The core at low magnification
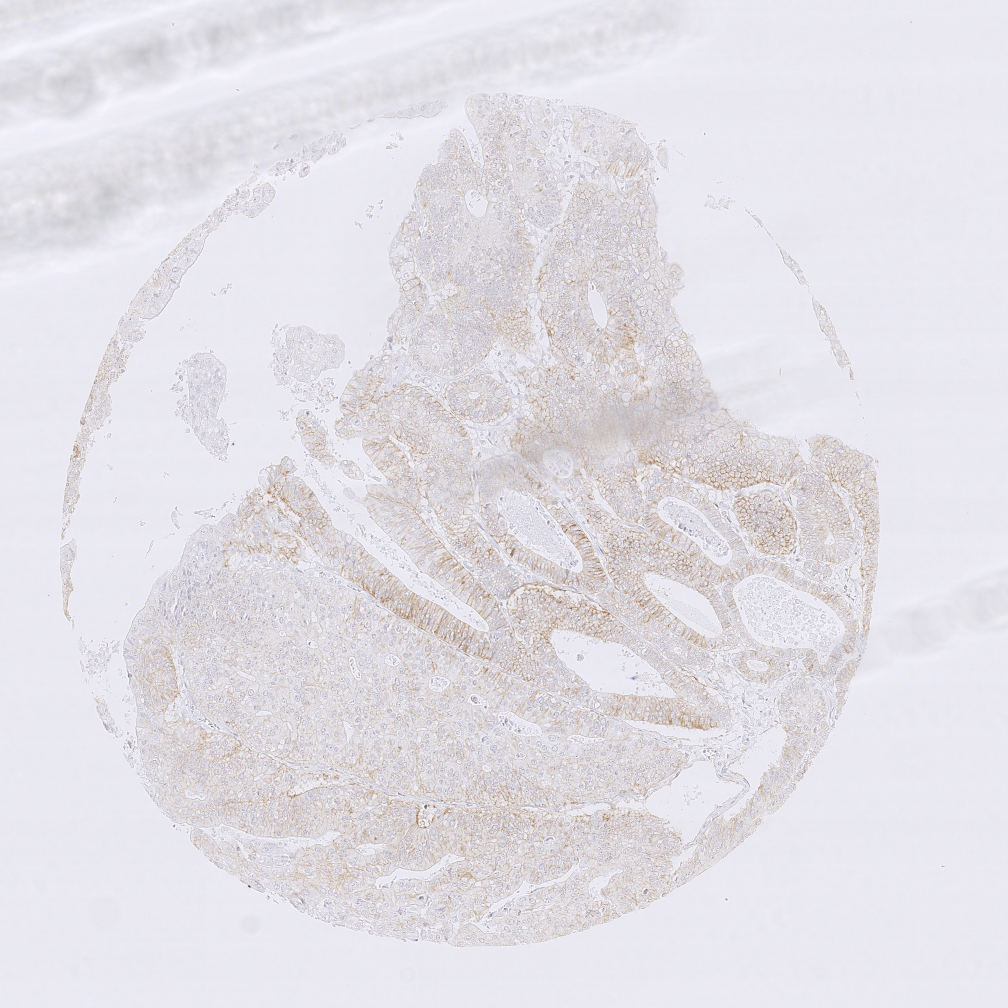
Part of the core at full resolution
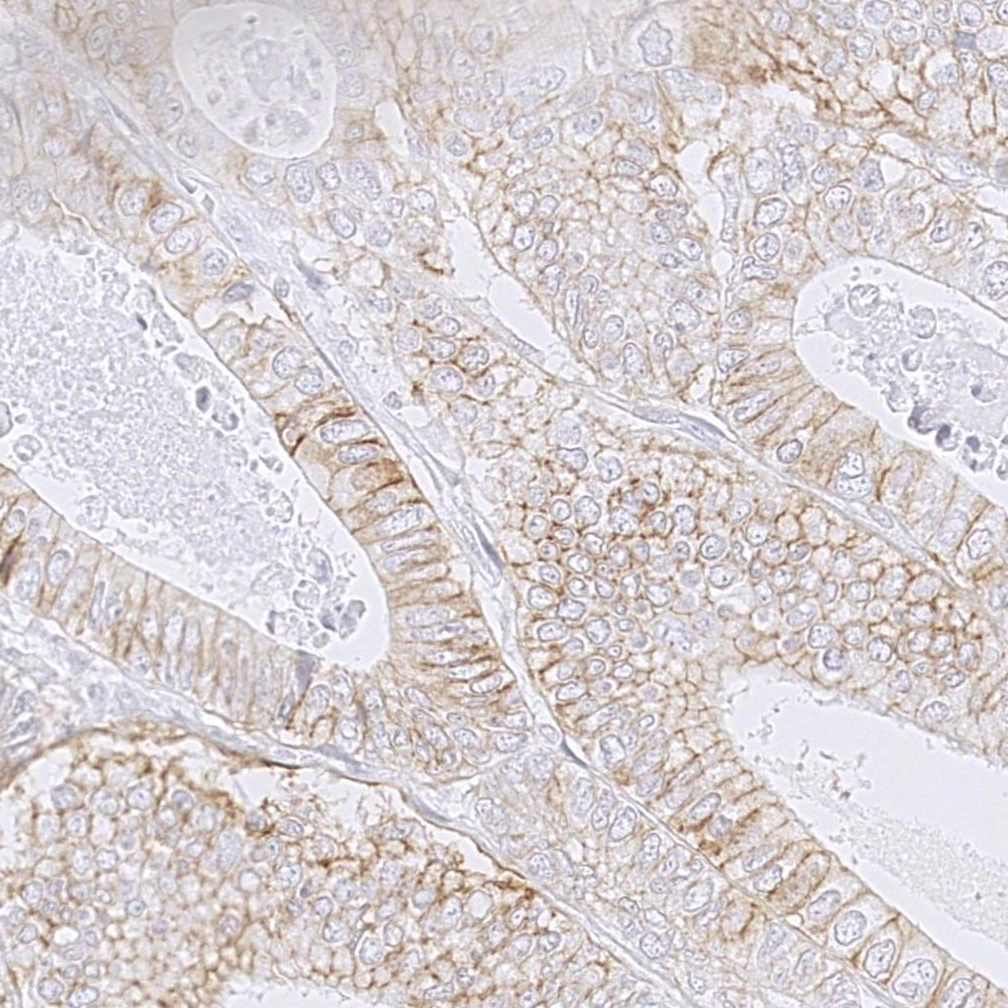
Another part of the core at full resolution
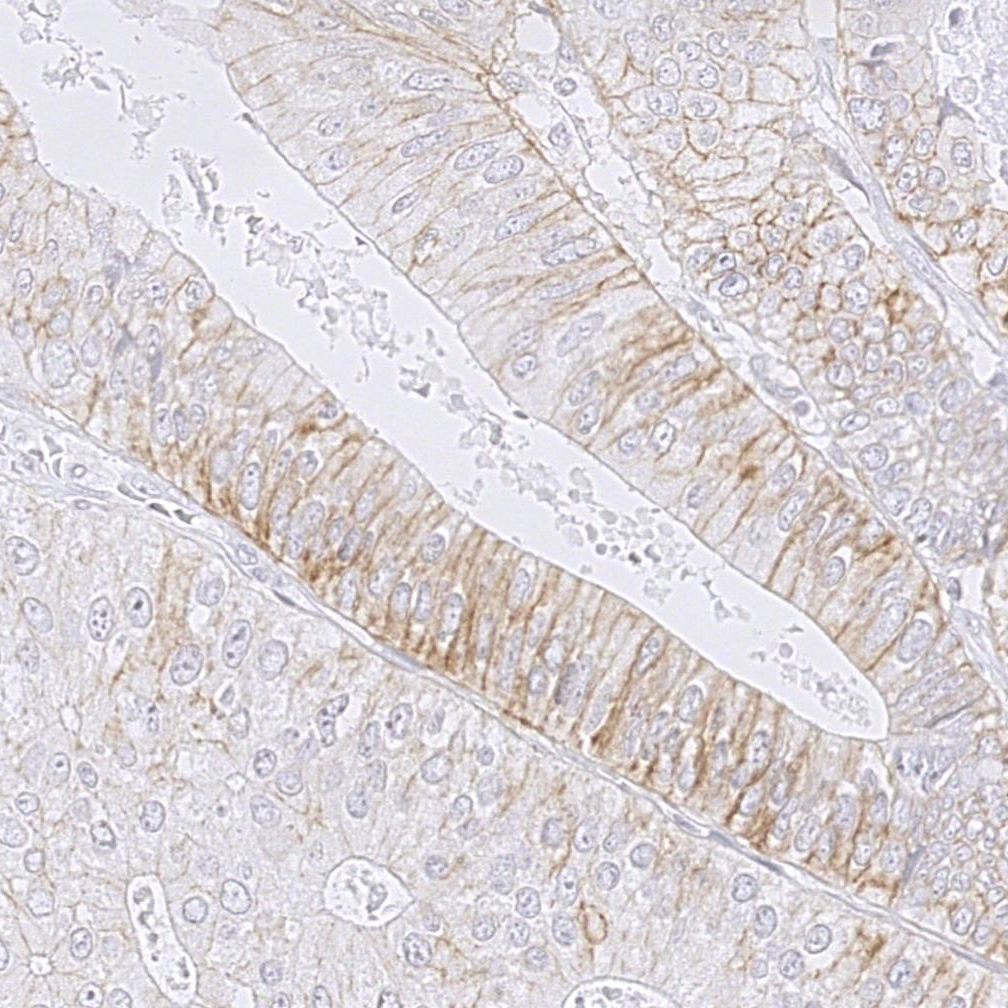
Tissue core of gastroesophageal adenocarcinoma, HER2 immunostain.
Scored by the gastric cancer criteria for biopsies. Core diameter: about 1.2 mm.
{"her2_score": "2+", "interpretation": "equivocal"}
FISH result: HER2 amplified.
Final HER2 status: positive.